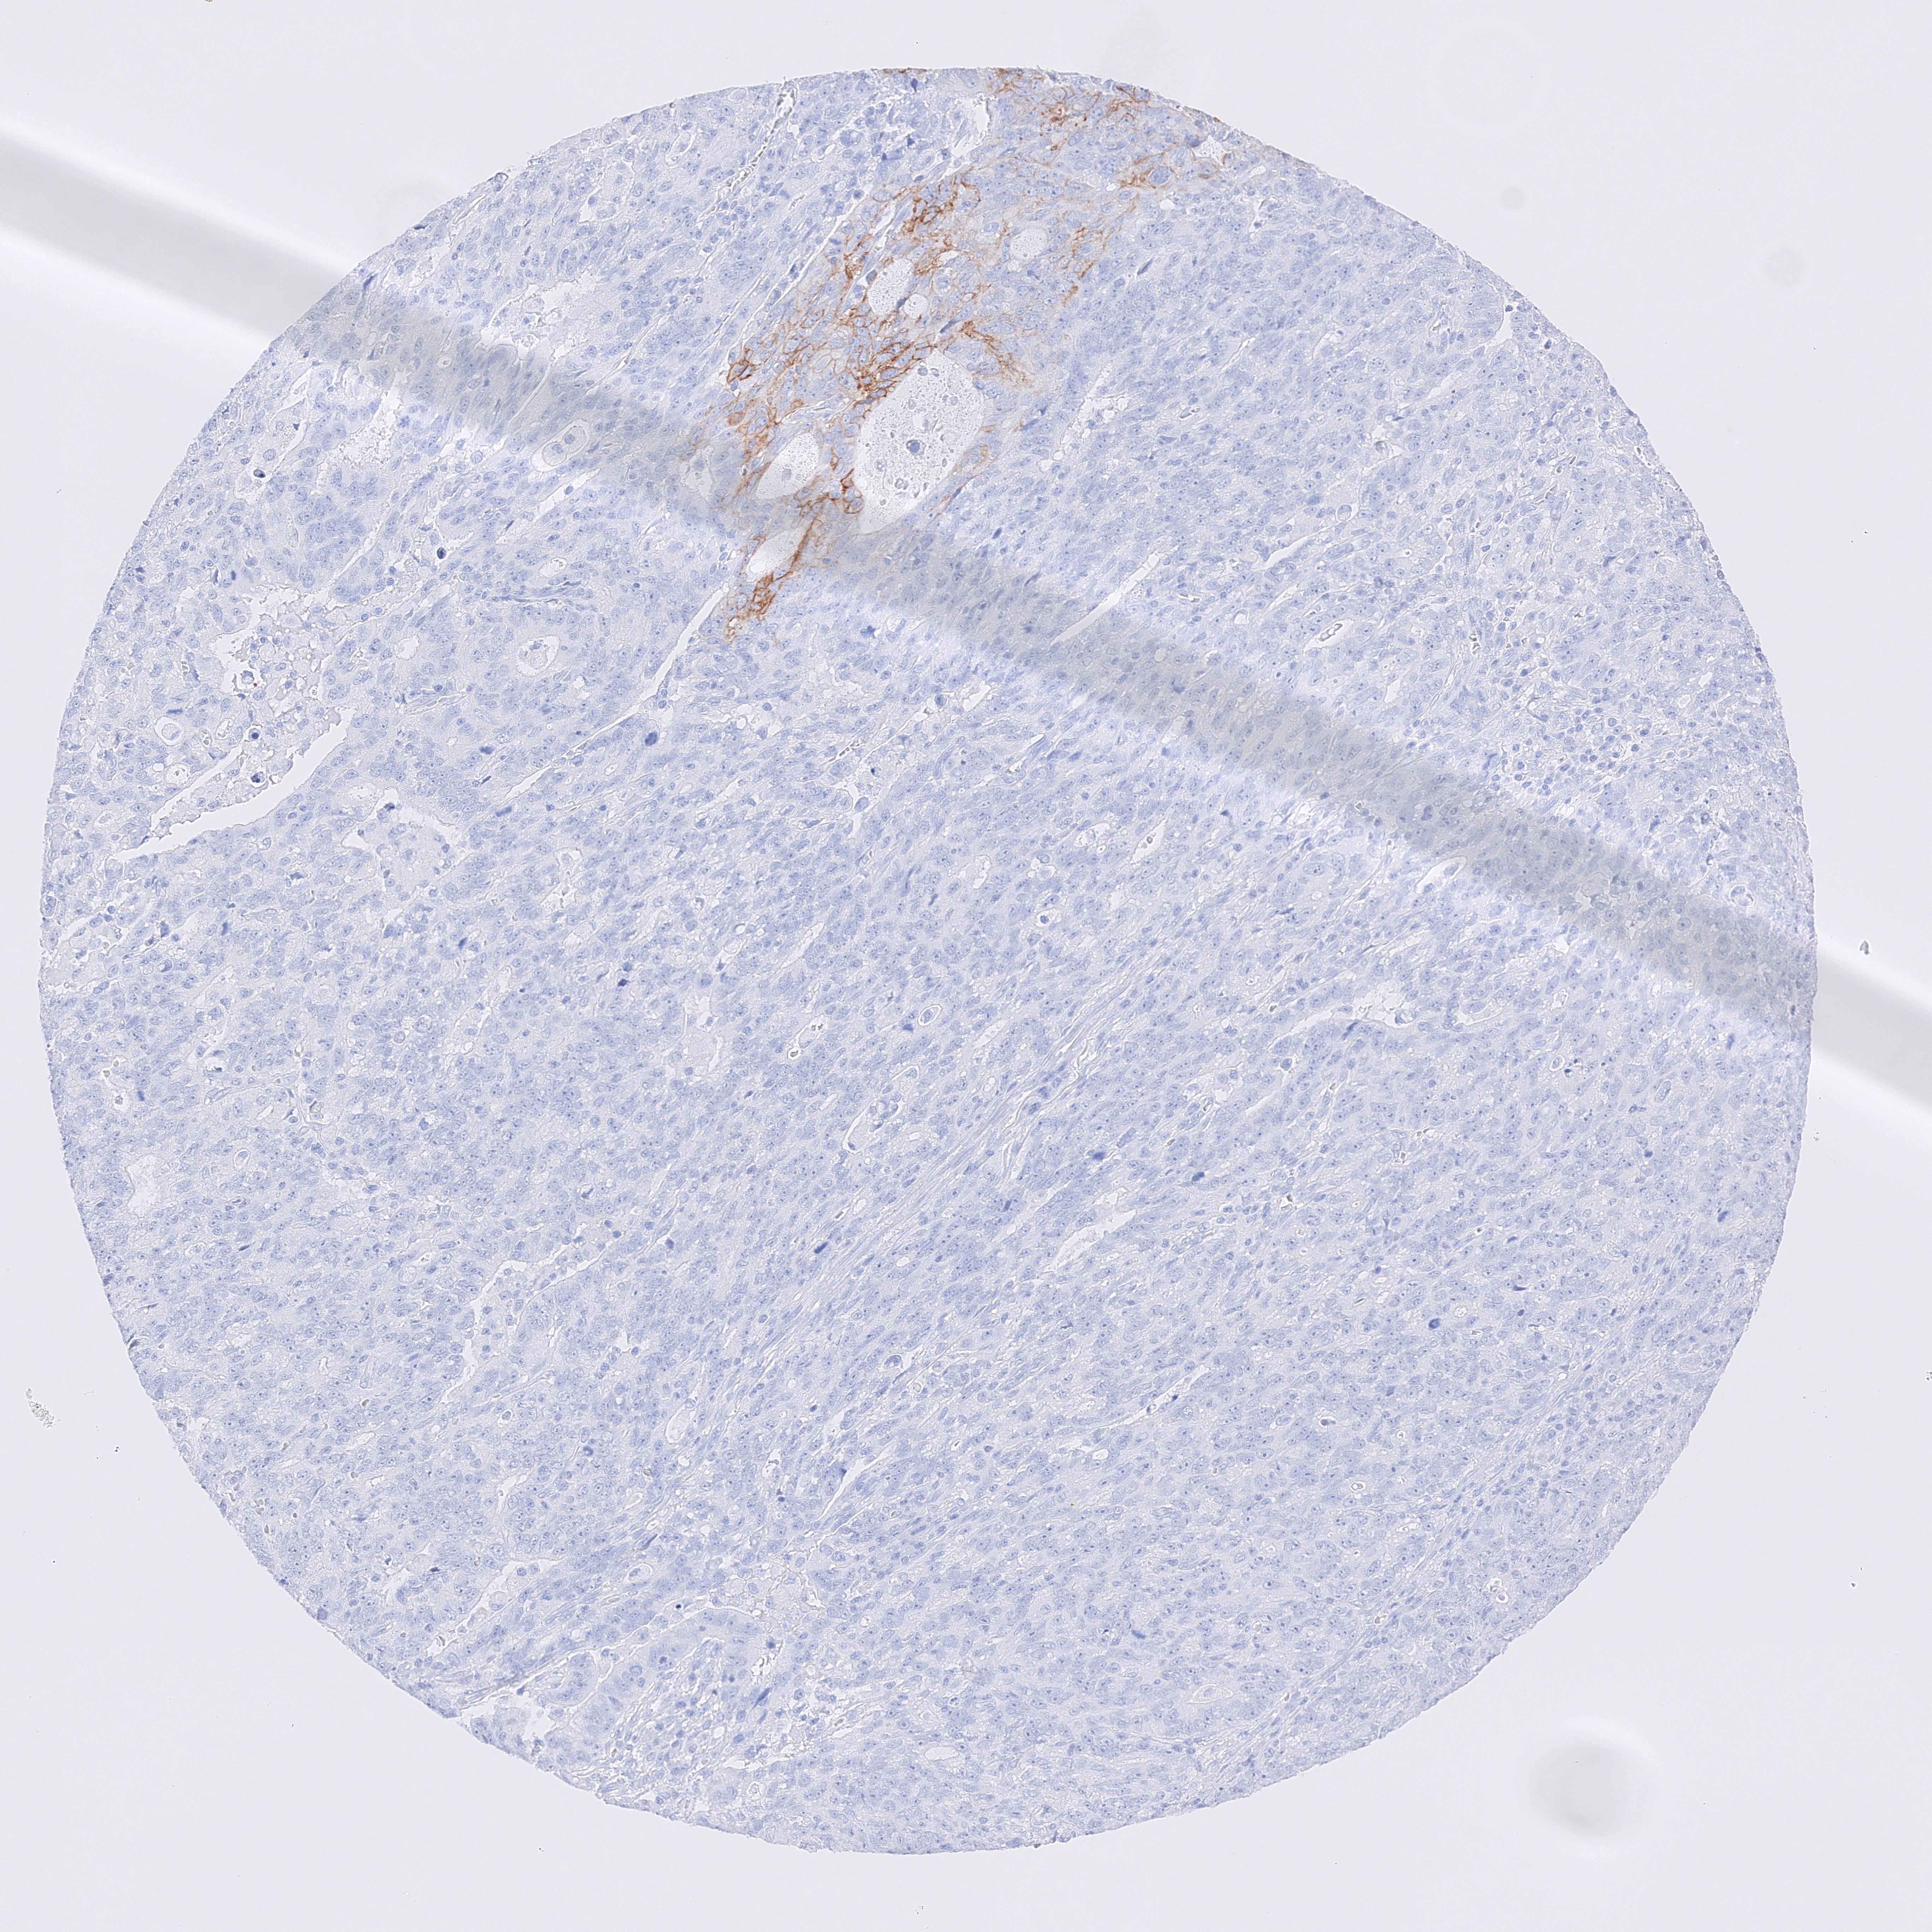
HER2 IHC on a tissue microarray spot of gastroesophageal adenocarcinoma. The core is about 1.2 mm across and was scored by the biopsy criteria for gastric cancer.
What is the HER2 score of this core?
Positive for HER2 by immunohistochemistry (score 3+).